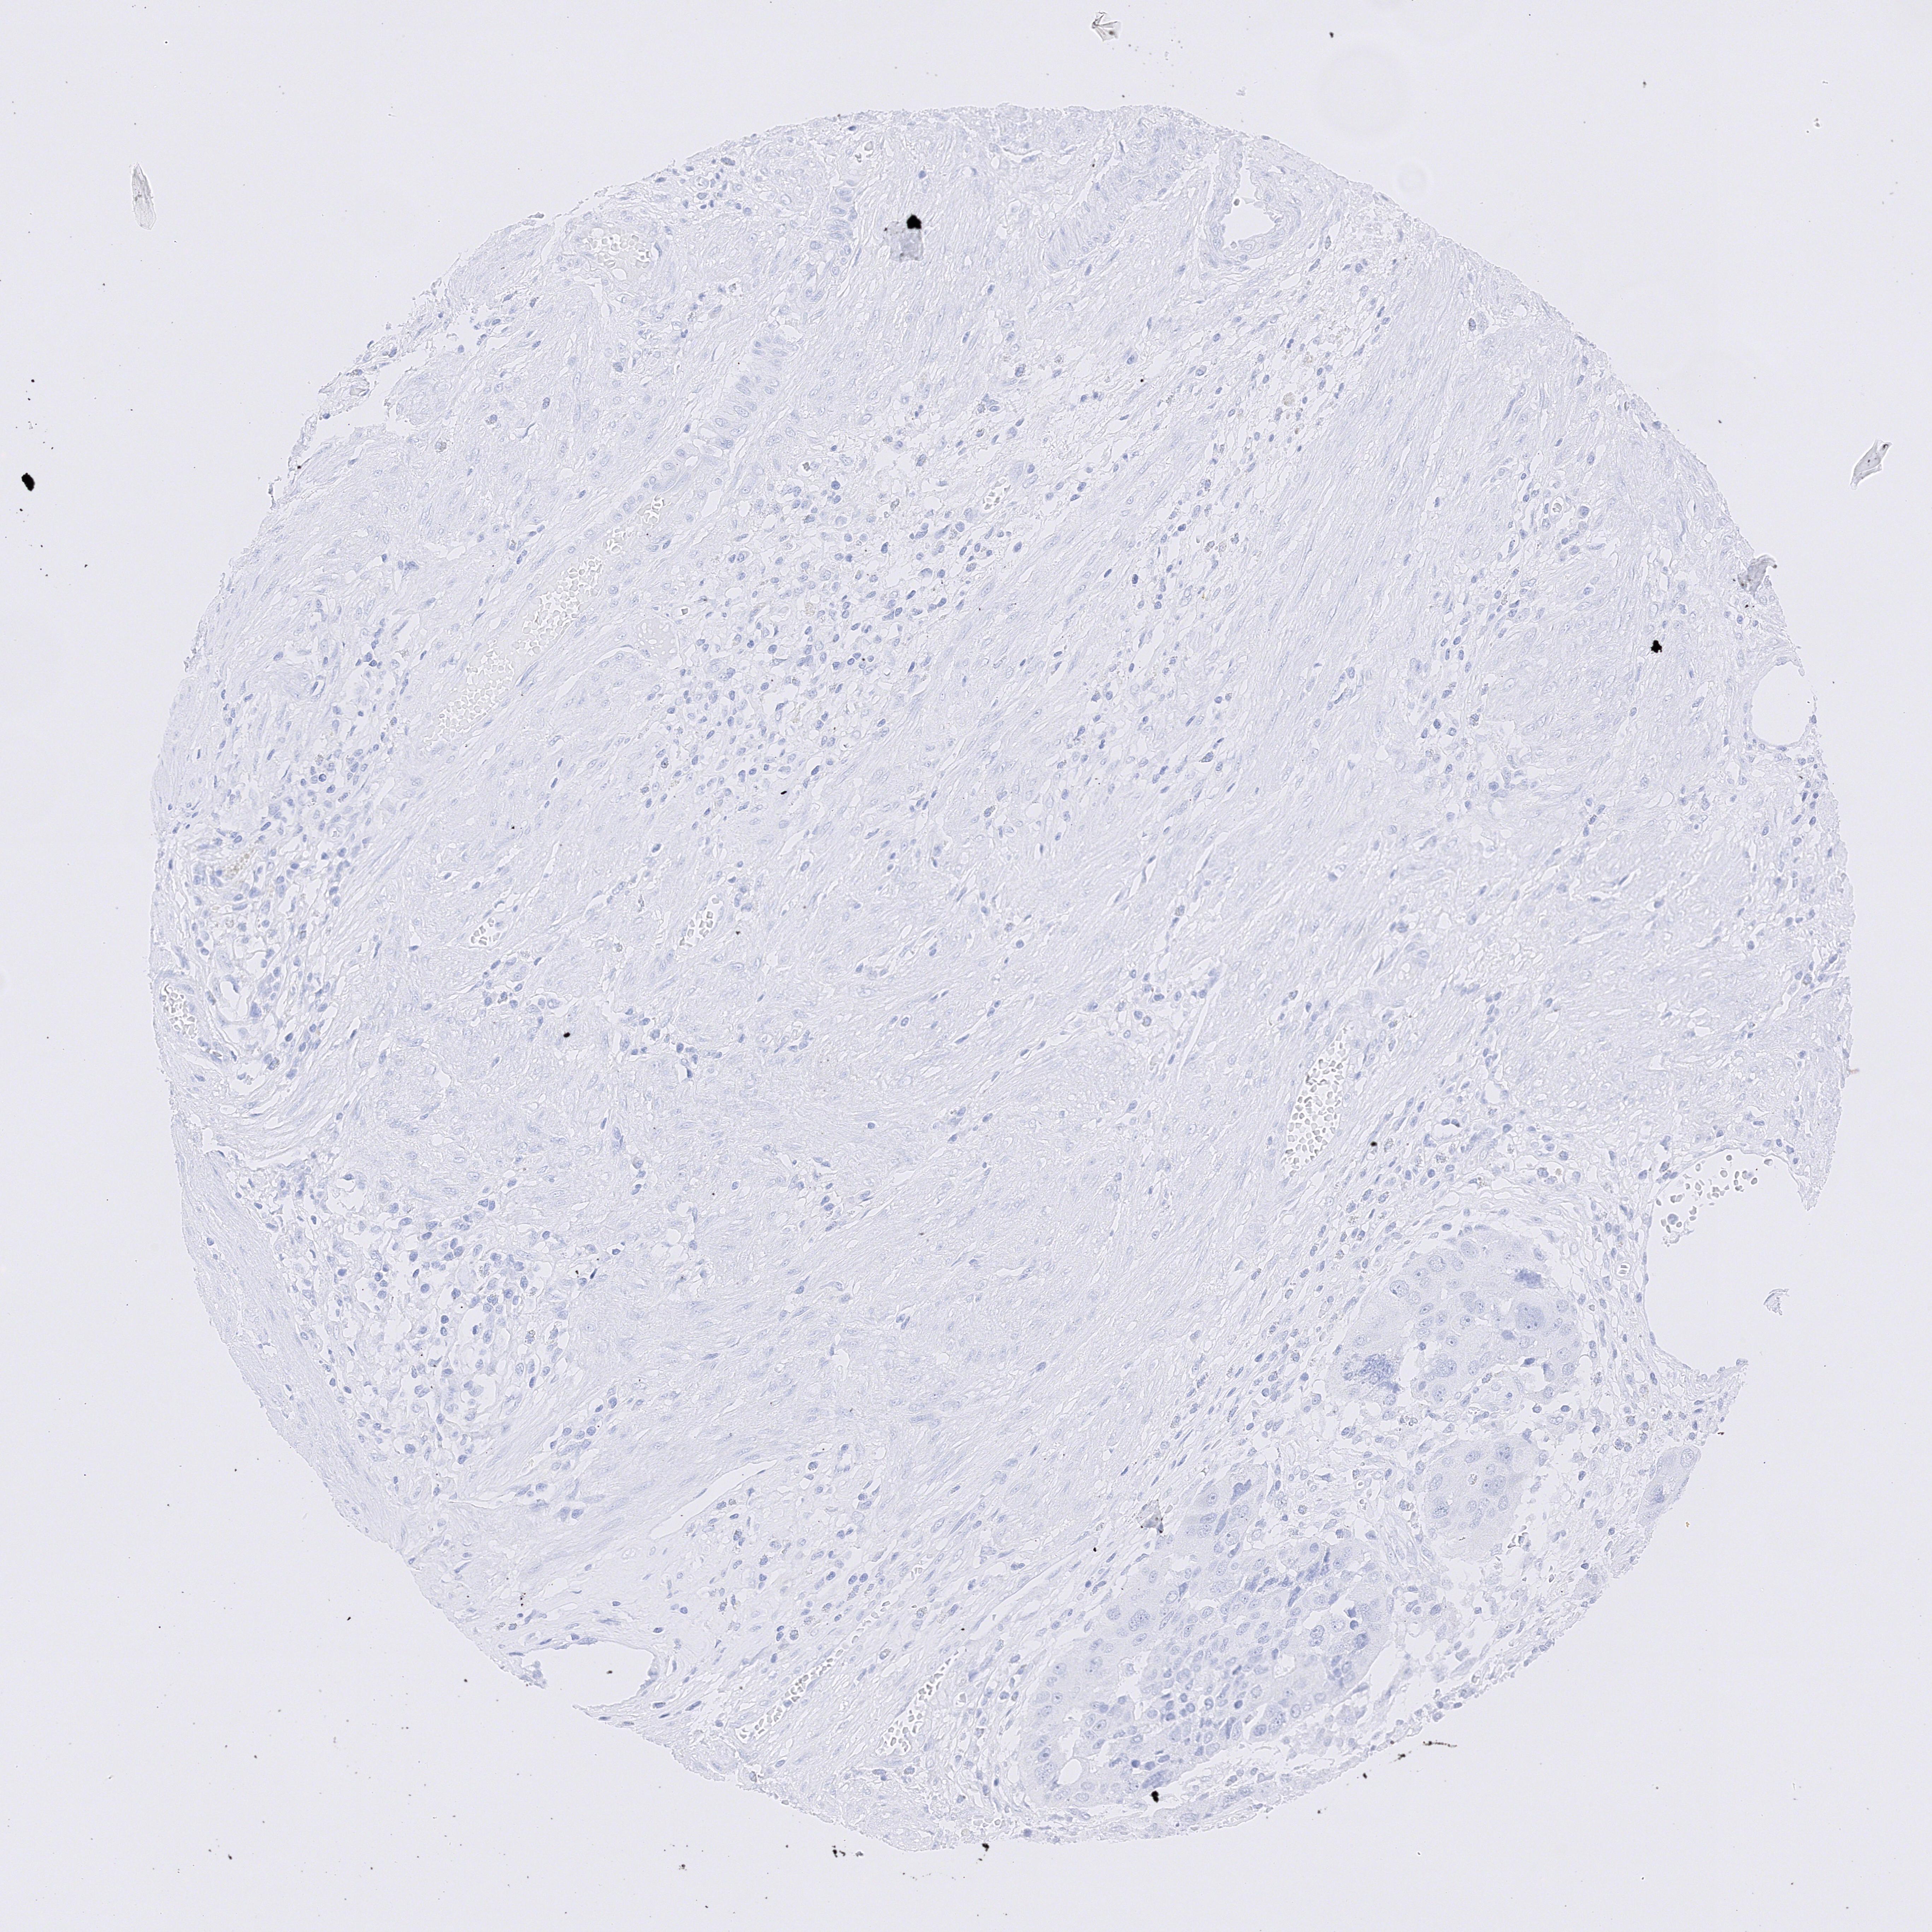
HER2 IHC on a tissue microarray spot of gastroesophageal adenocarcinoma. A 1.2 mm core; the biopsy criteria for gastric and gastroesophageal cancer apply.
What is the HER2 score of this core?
IHC score 0, defined as no membrane staining, or staining in fewer than 5 tumor cells. The result is negative.